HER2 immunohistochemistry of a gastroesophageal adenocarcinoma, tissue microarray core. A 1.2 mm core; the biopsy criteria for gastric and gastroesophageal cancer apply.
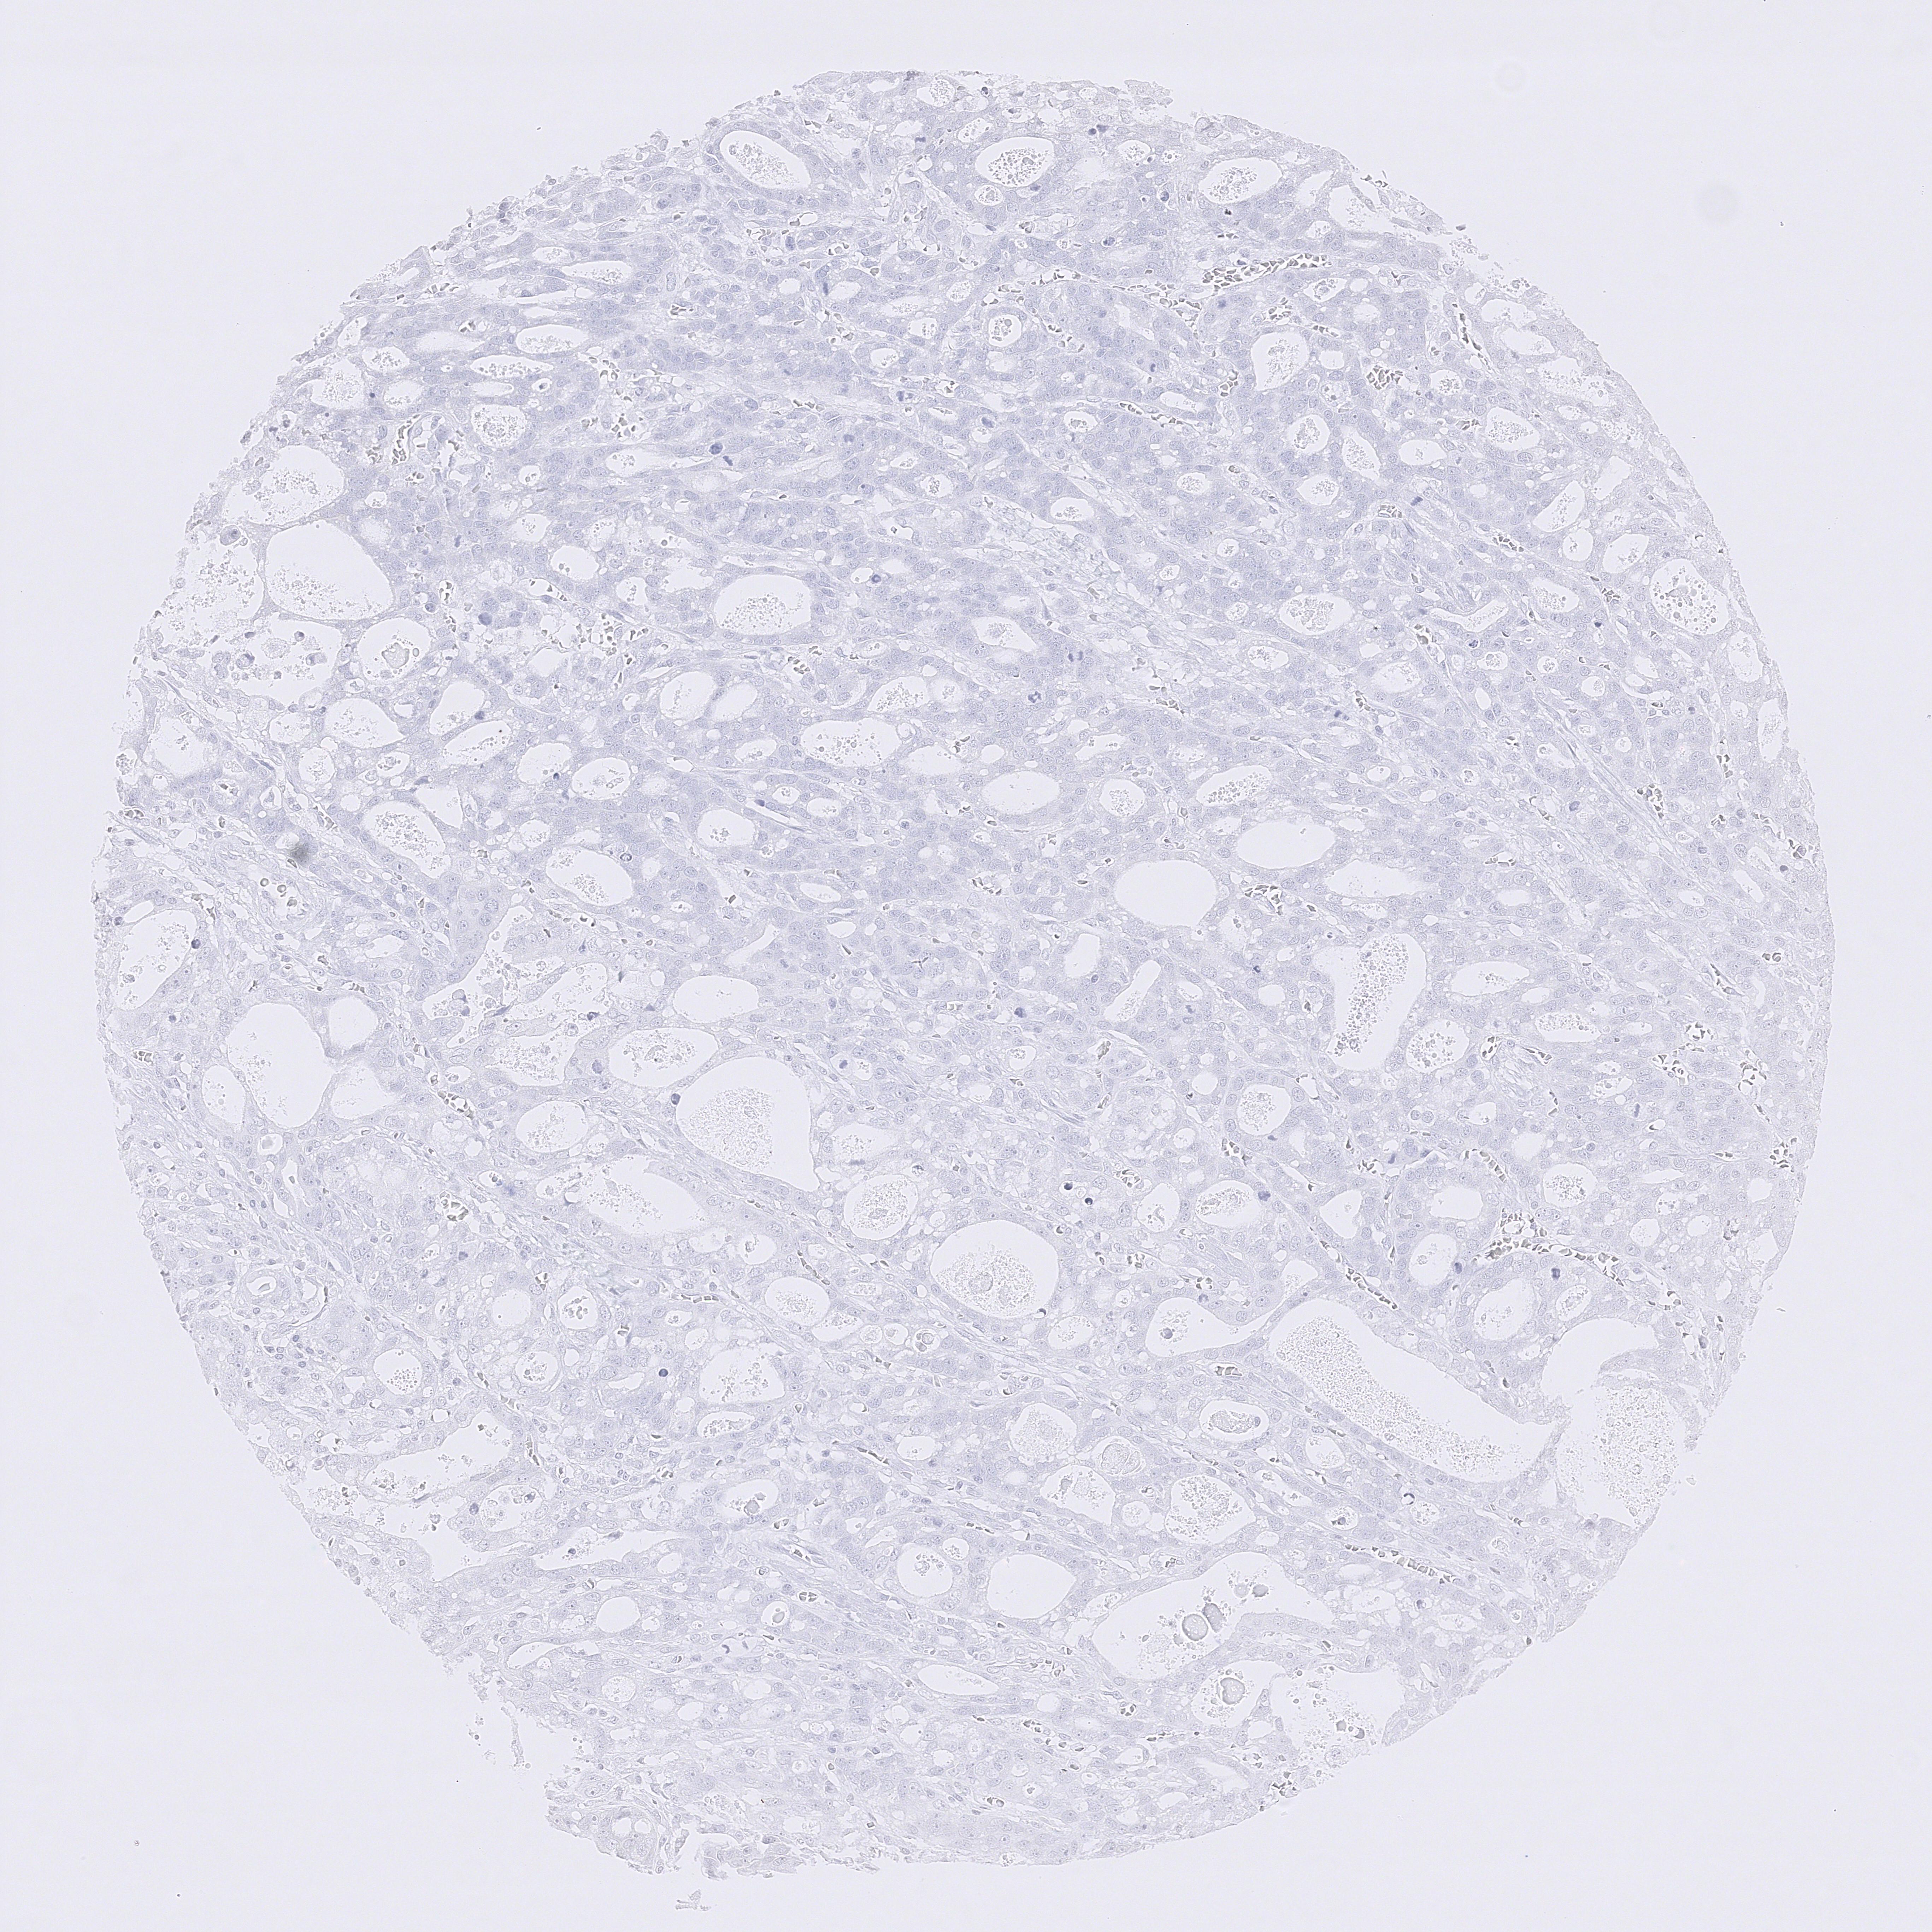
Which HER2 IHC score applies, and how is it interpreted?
HER2 score: 0 (negative).